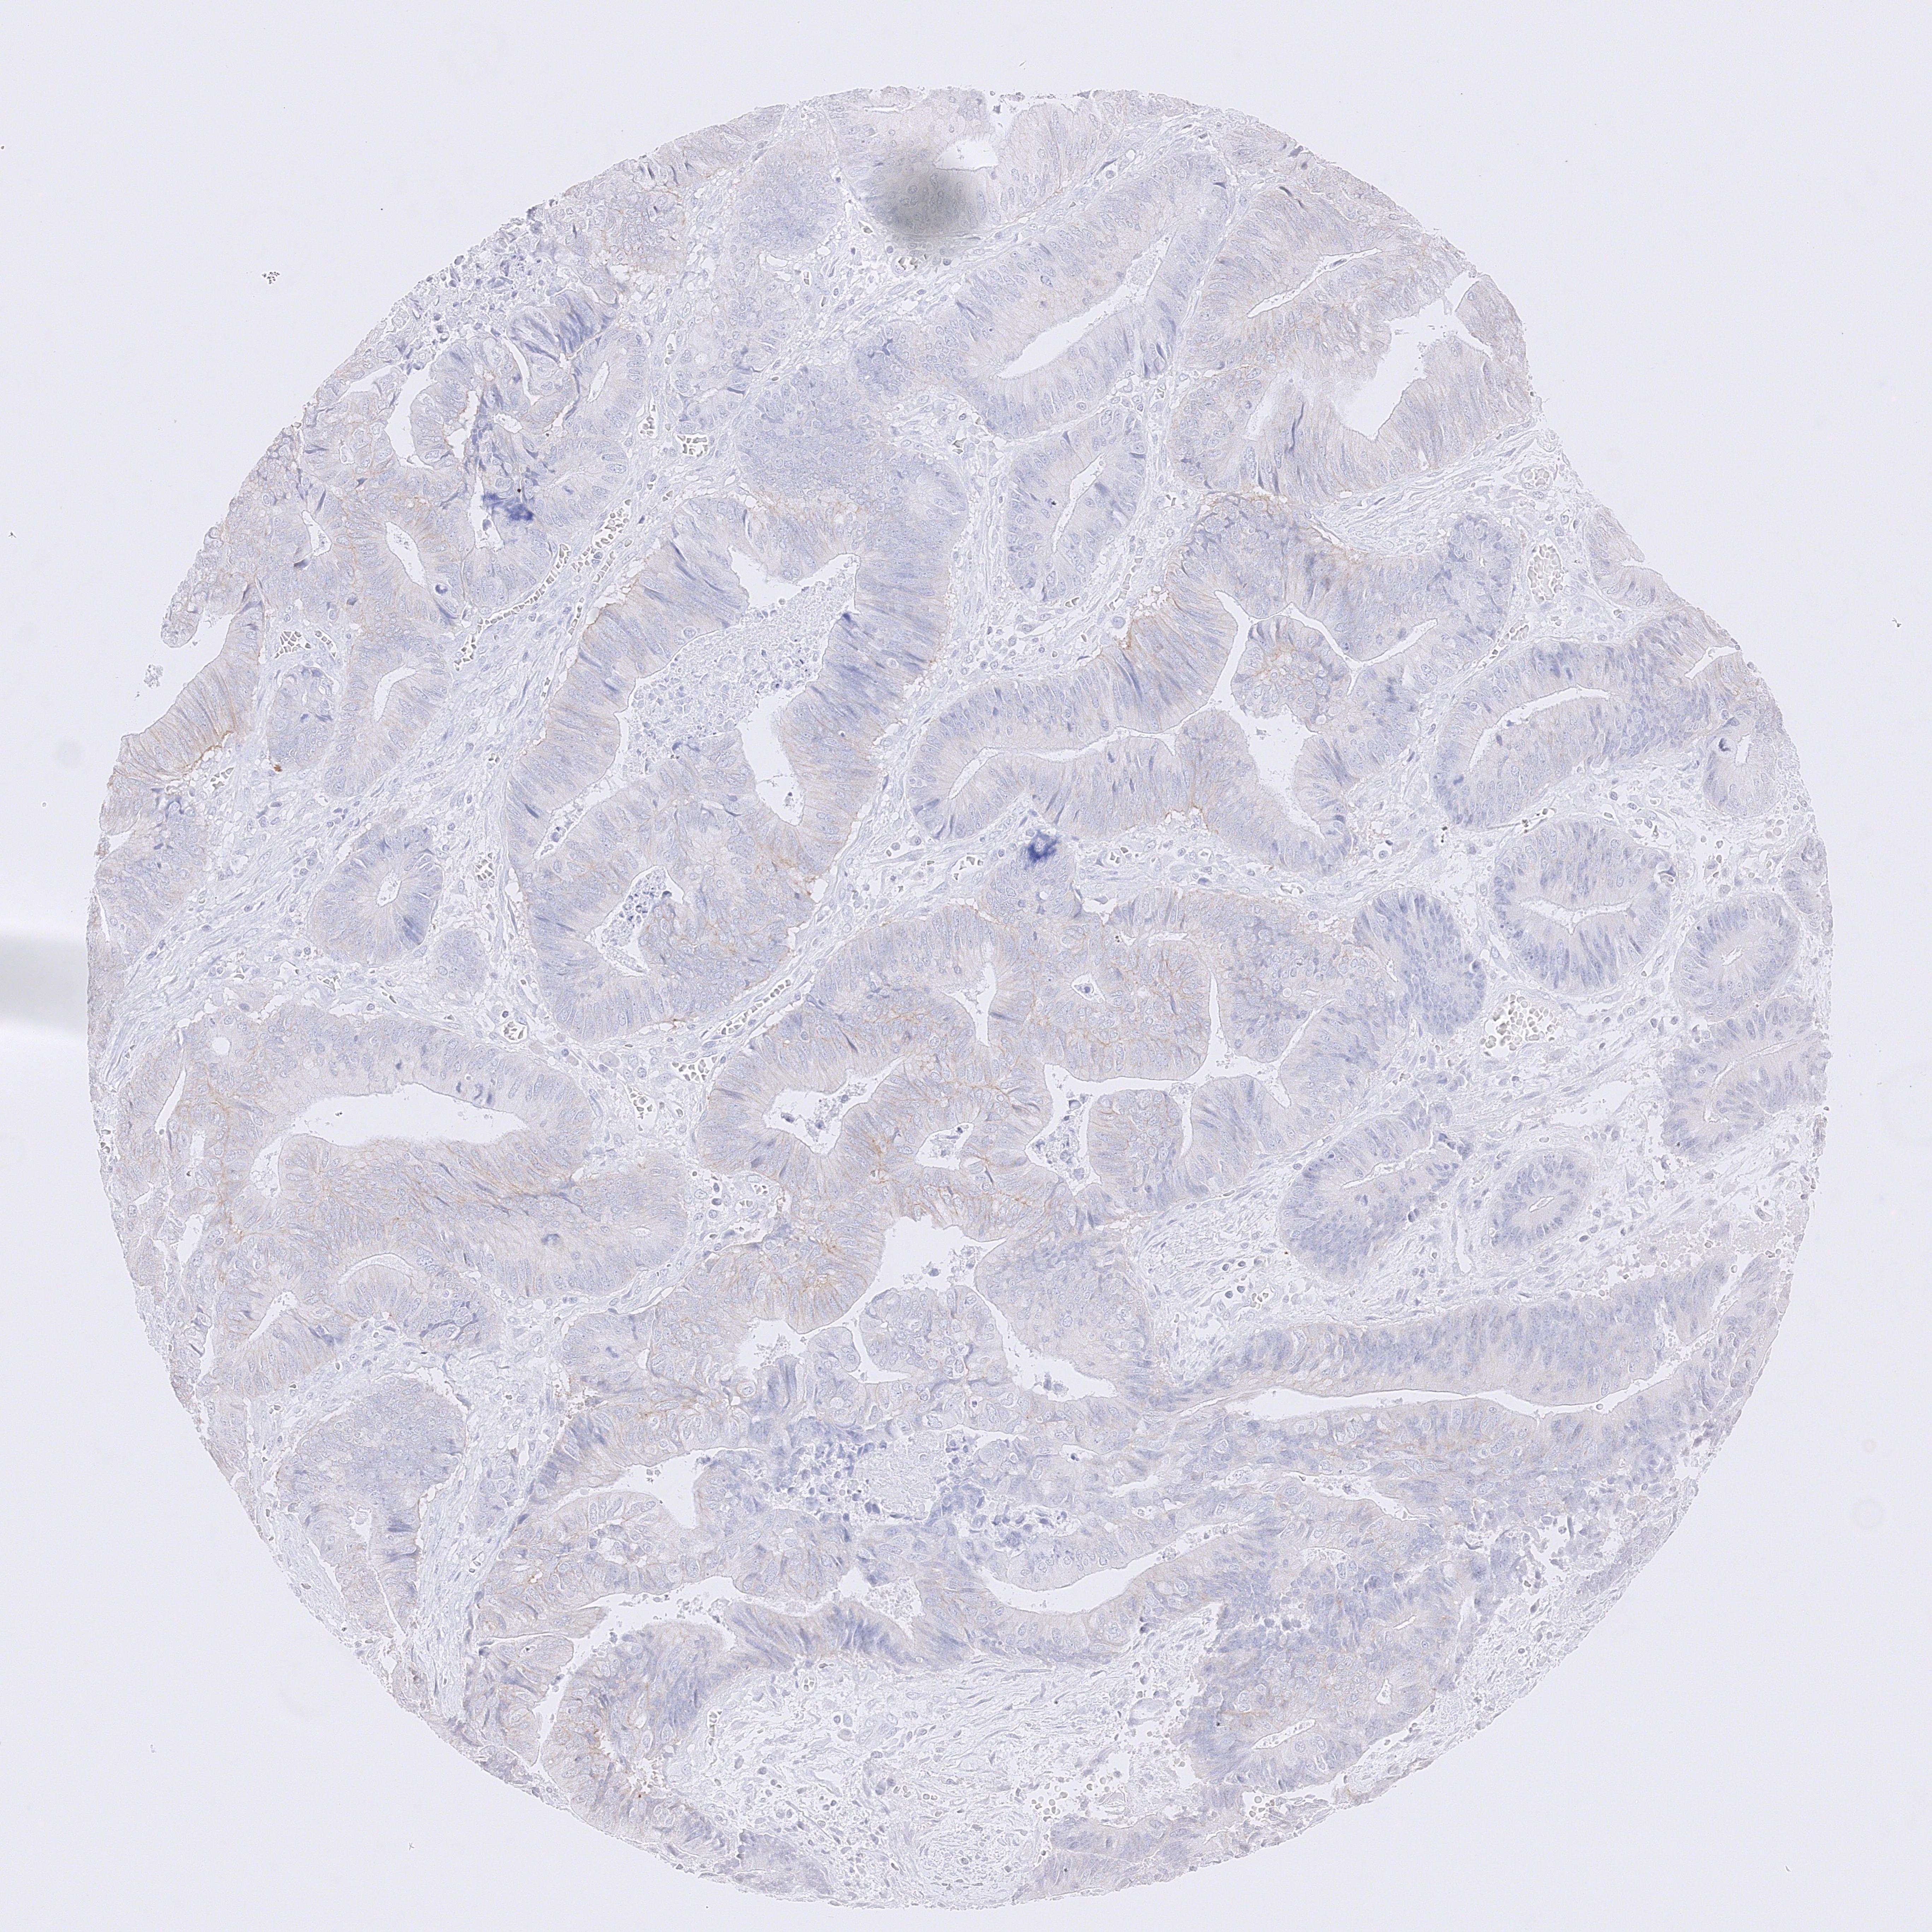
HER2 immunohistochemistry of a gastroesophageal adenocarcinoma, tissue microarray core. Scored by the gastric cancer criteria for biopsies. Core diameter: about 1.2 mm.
Negative for HER2 by immunohistochemistry (score 0).